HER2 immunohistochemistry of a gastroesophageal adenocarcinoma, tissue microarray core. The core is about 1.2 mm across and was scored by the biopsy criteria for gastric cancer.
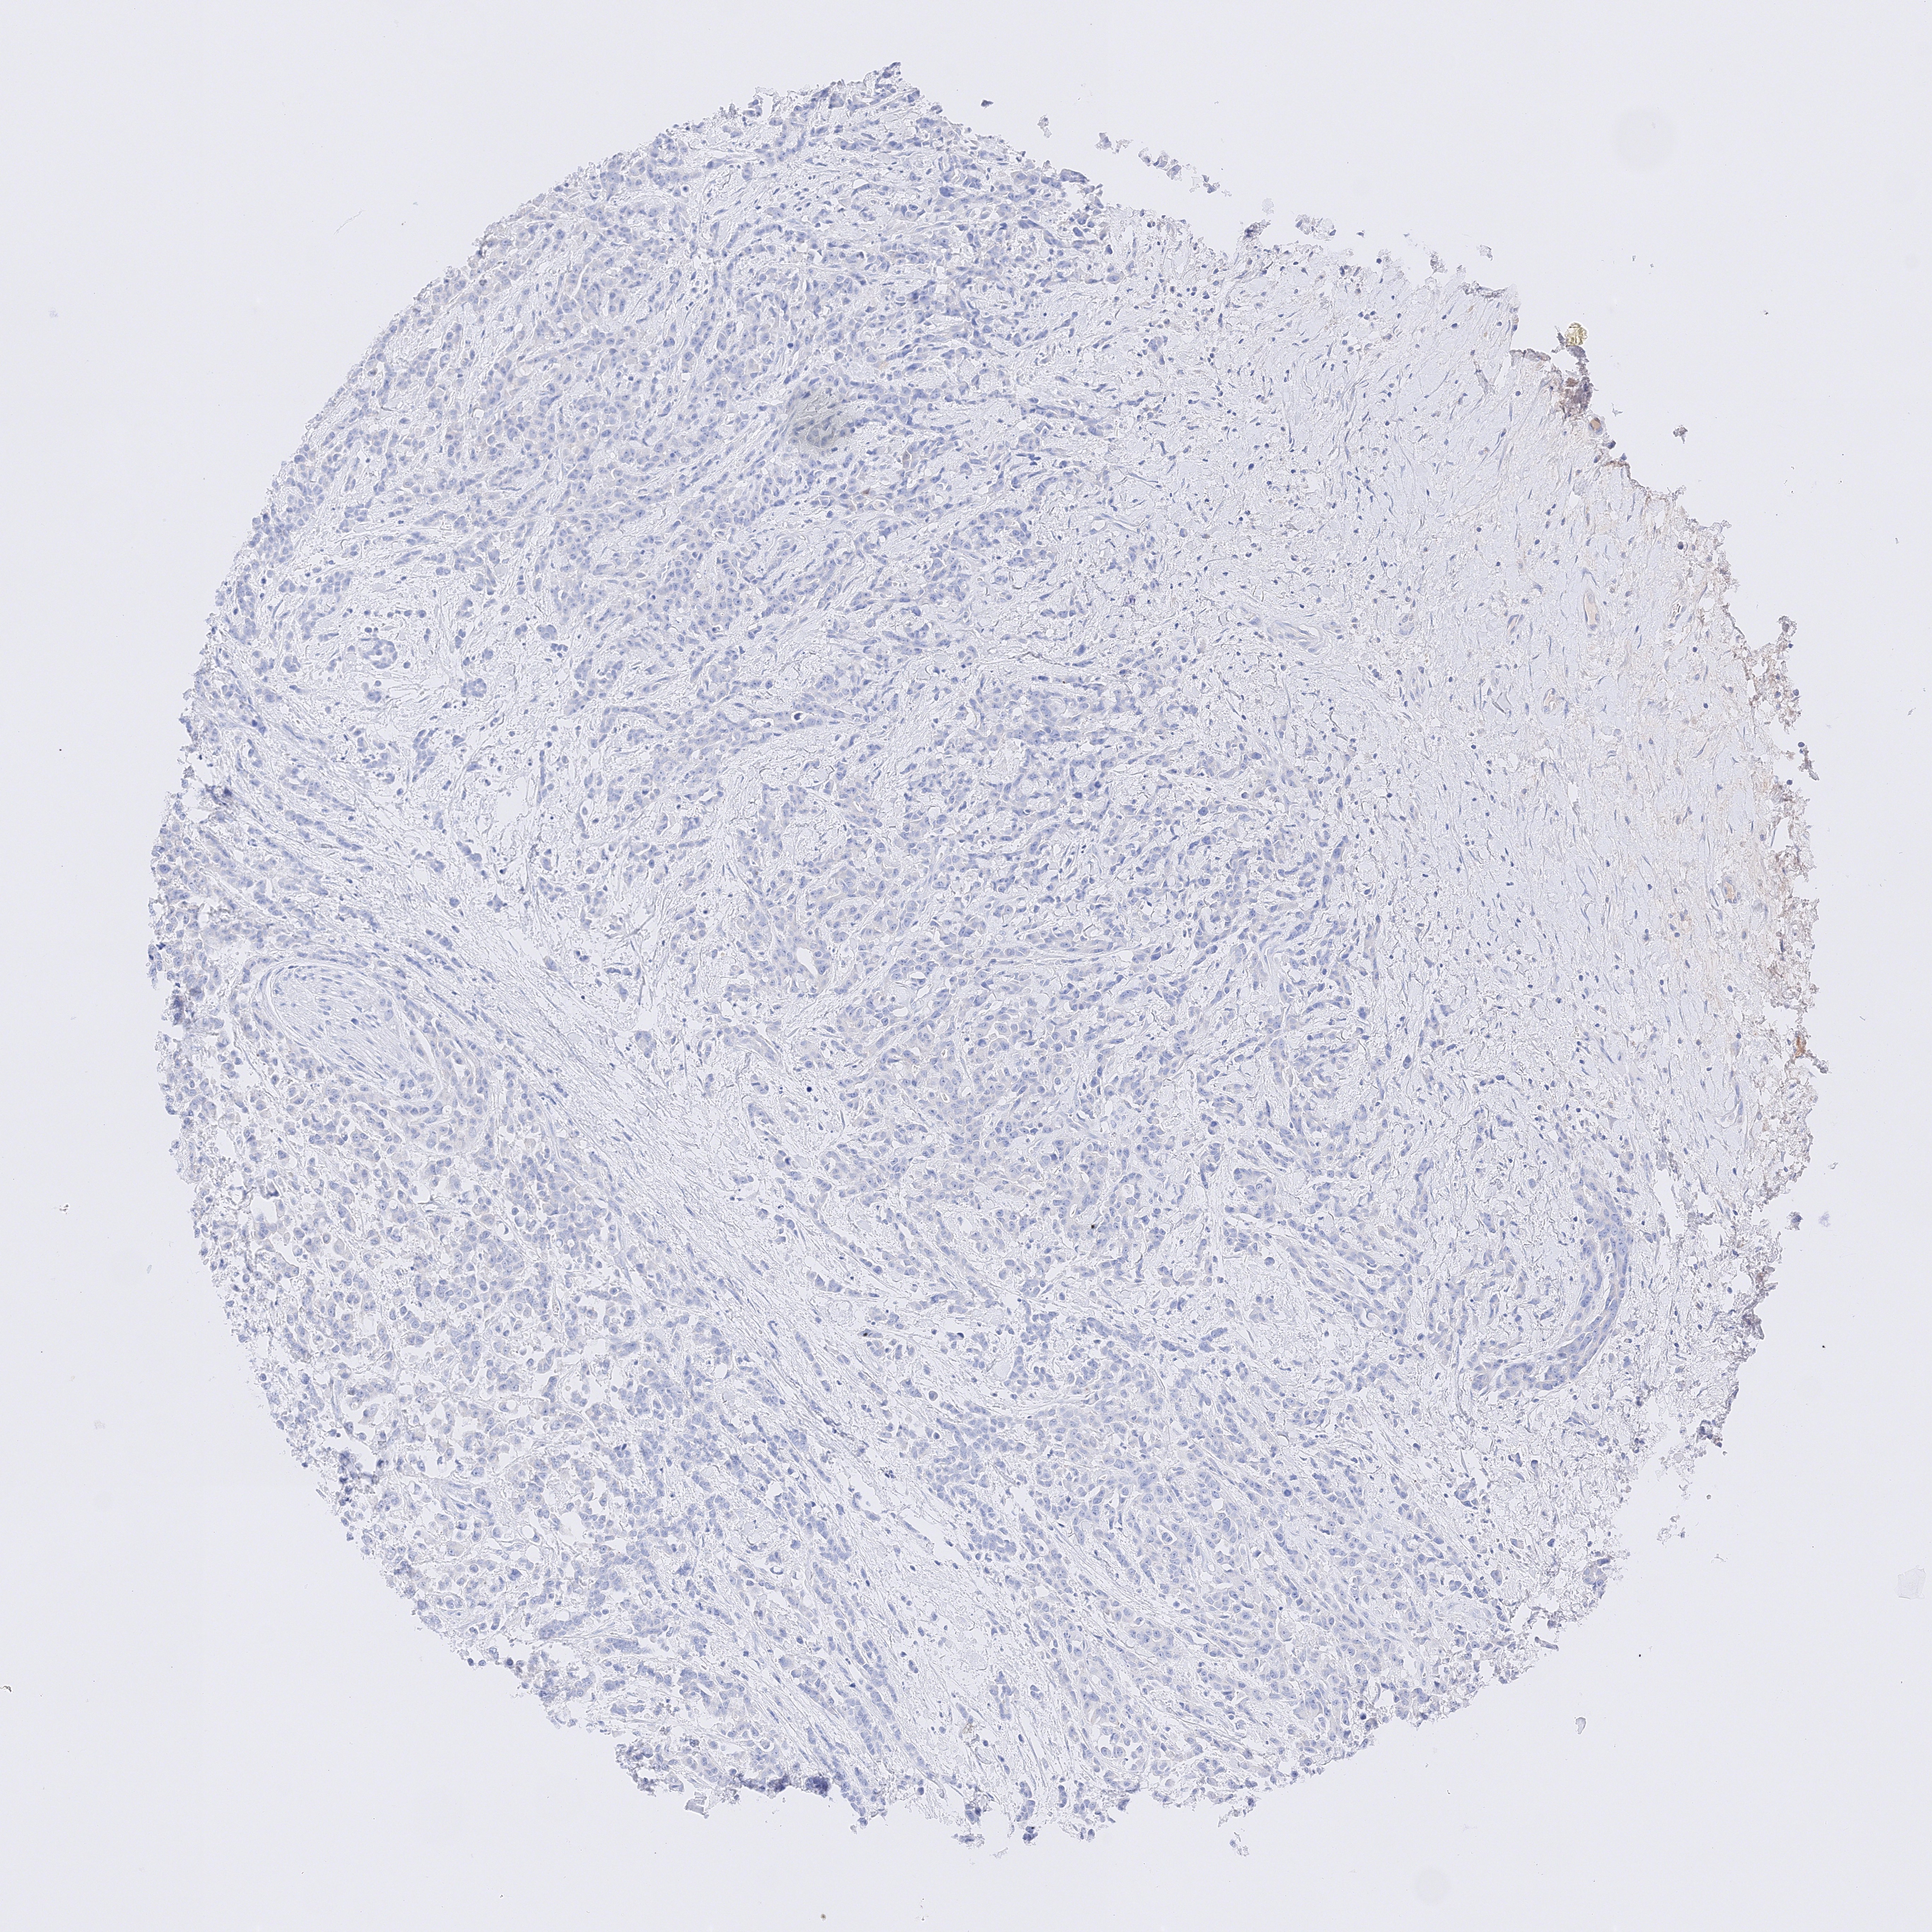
This core's HER2 status is negative.